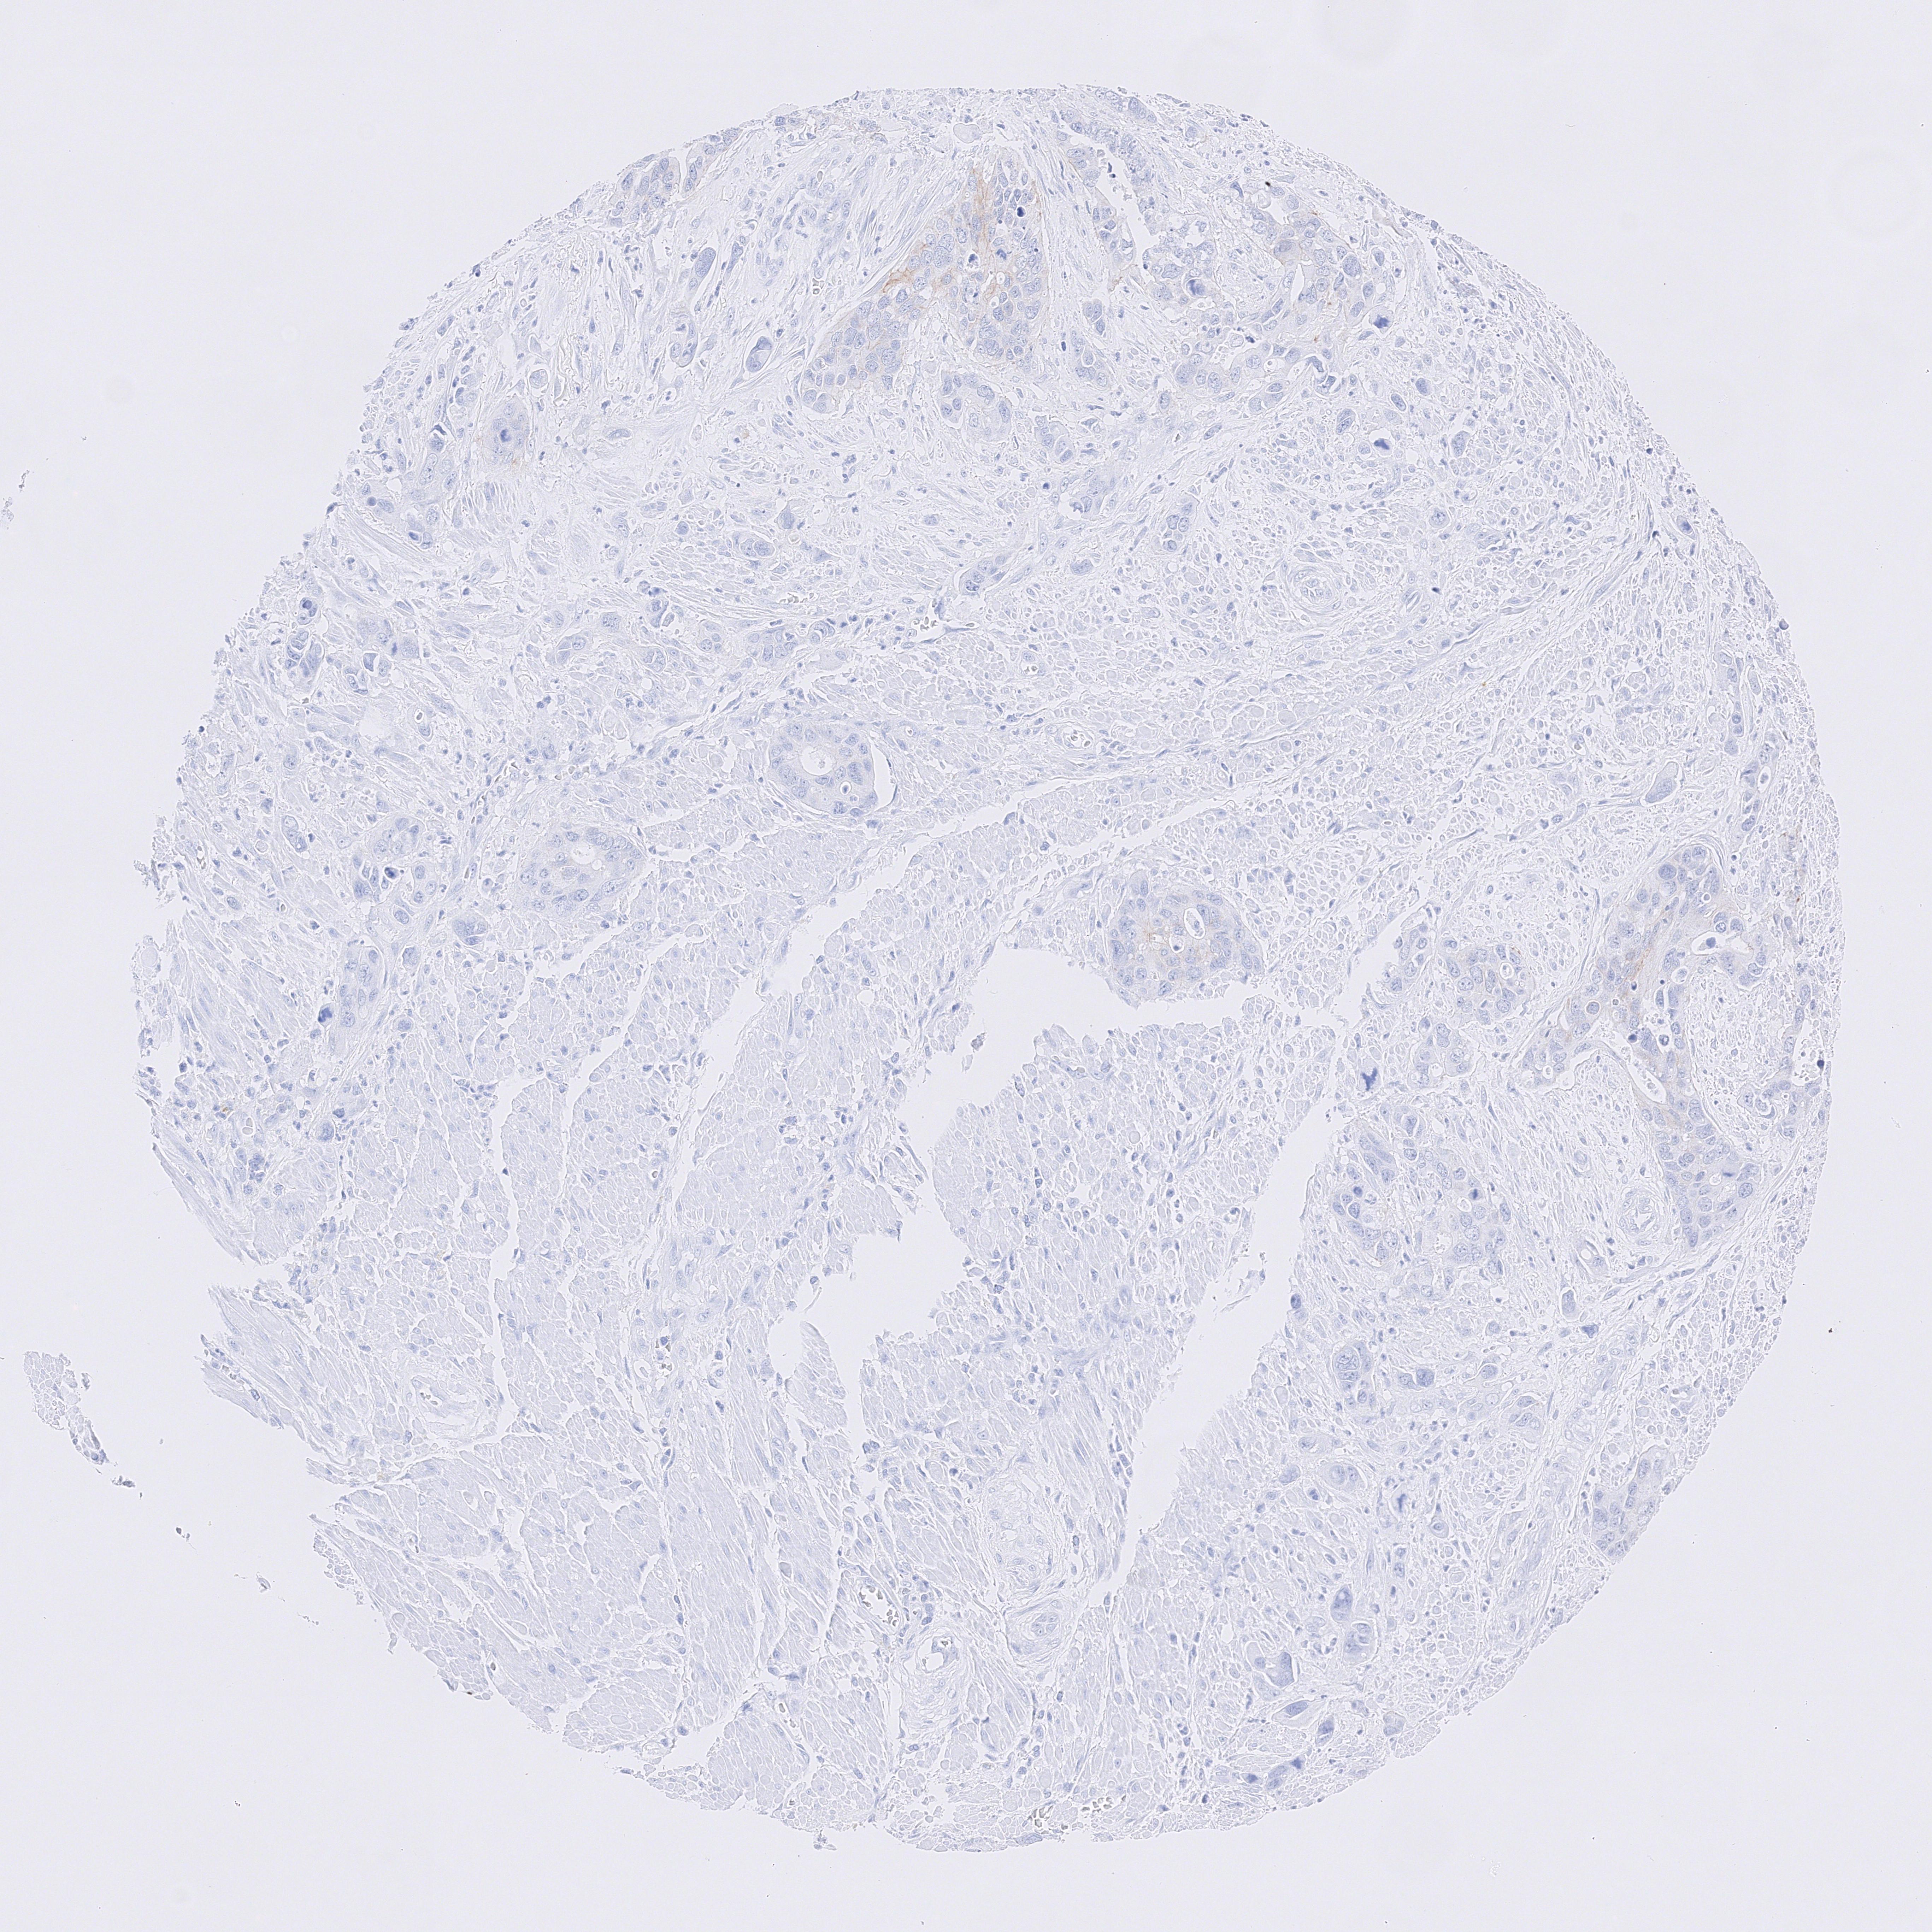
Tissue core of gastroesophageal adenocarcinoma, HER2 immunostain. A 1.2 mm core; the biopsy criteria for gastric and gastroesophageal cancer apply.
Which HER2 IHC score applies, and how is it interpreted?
Negative for HER2 by immunohistochemistry (score 0).